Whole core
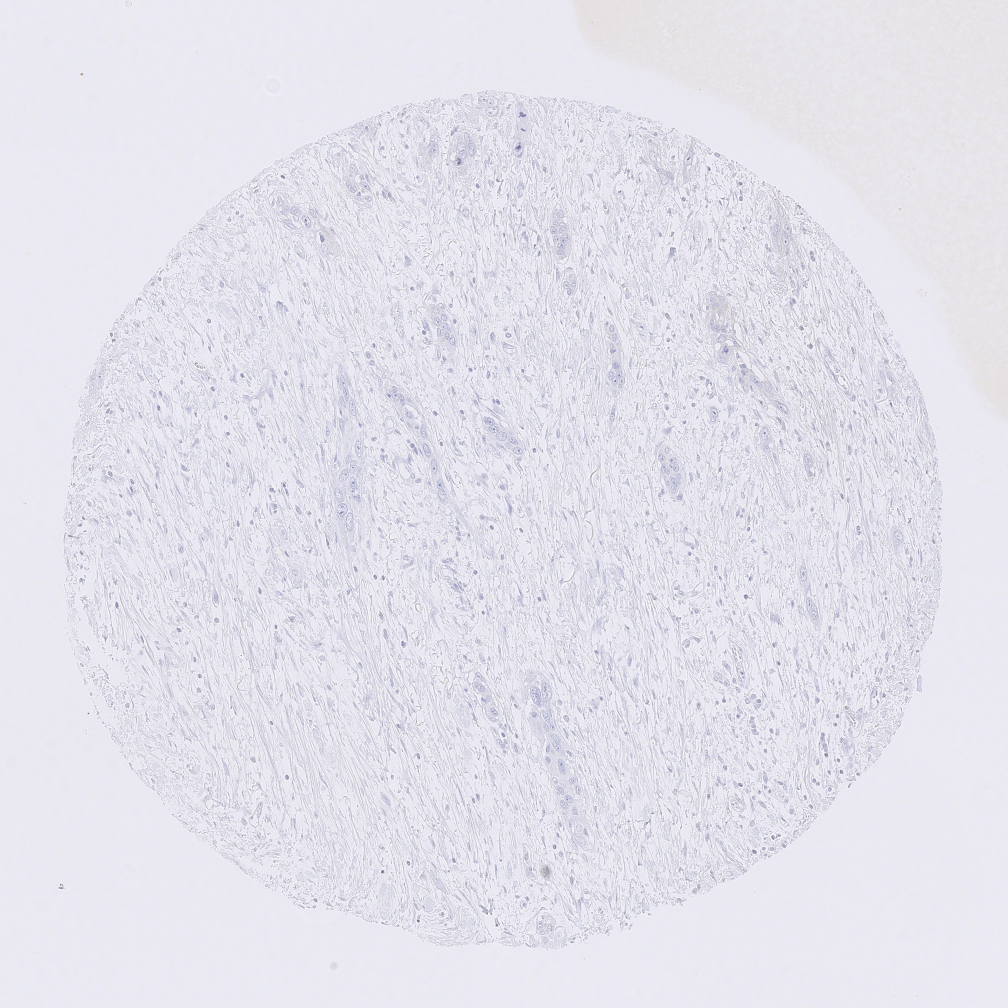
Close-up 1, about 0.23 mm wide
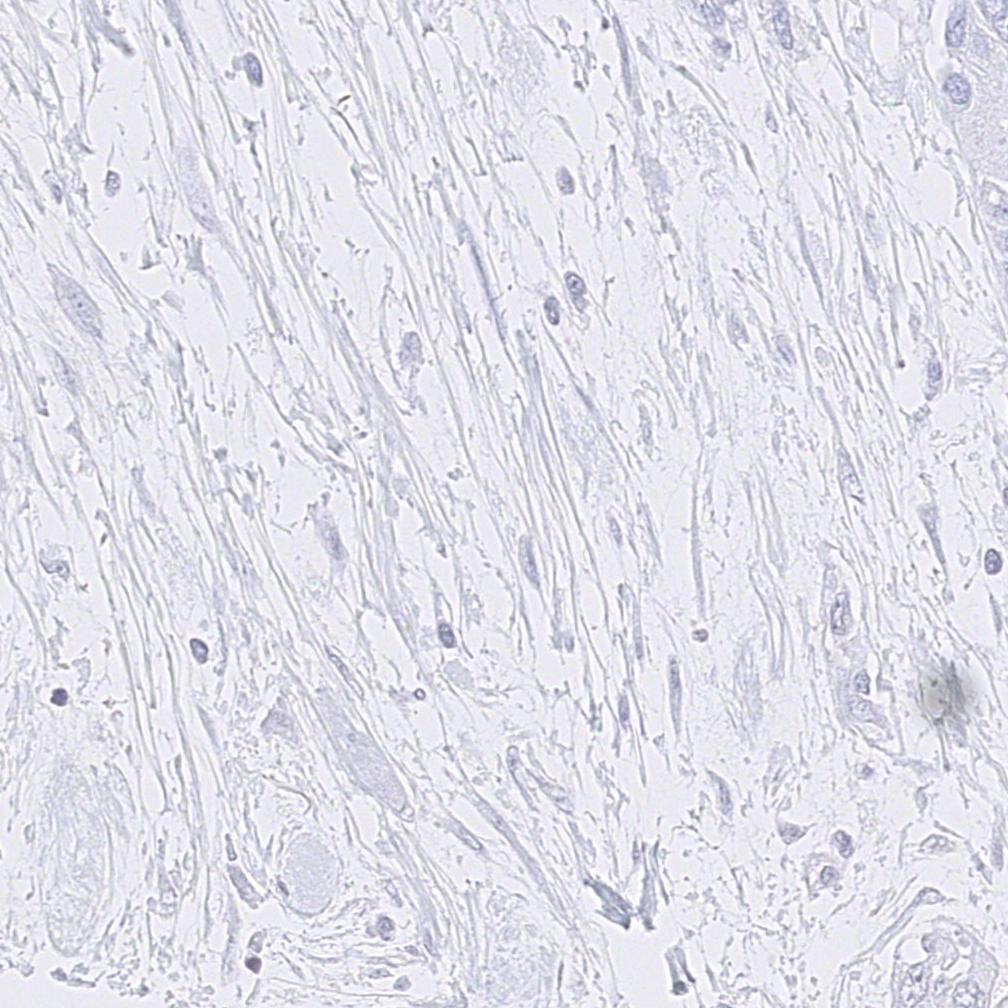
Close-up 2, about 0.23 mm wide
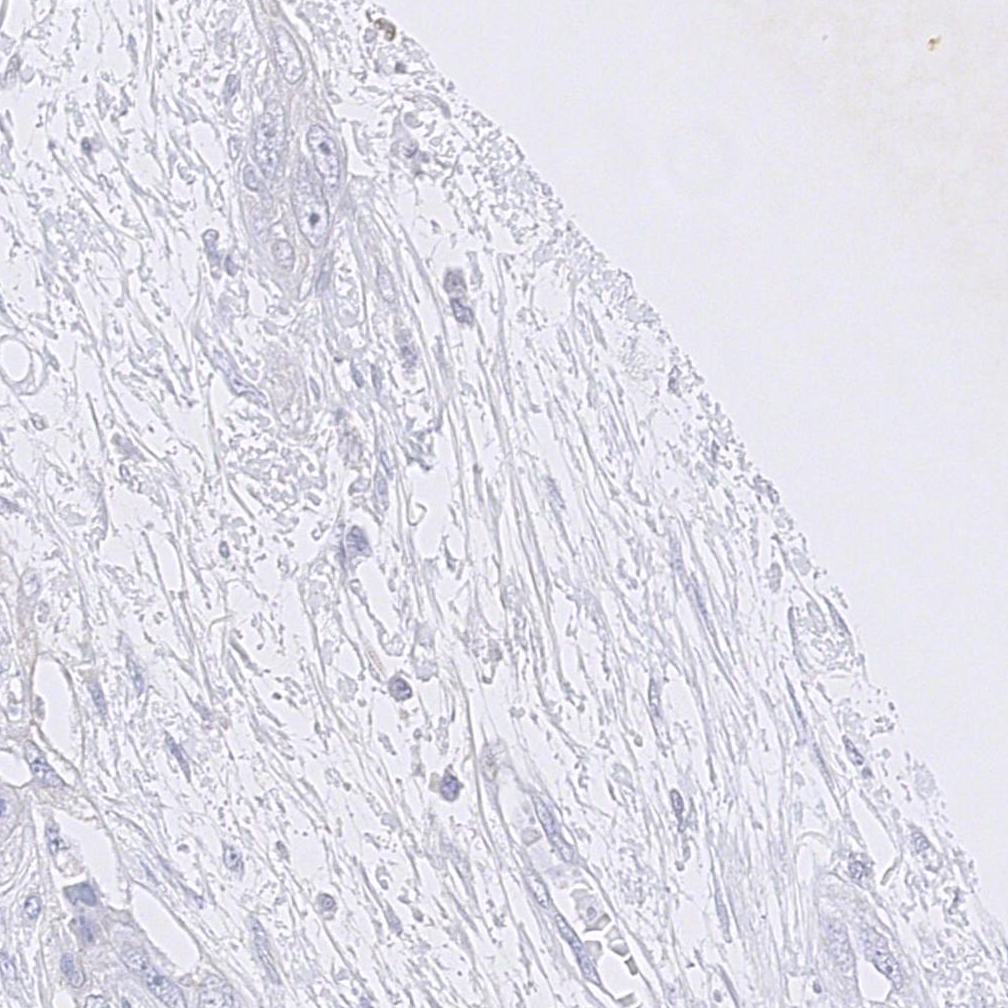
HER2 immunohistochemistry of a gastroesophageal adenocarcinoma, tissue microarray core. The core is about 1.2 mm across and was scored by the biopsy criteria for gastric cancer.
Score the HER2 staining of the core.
Negative for HER2 by immunohistochemistry (score 0).